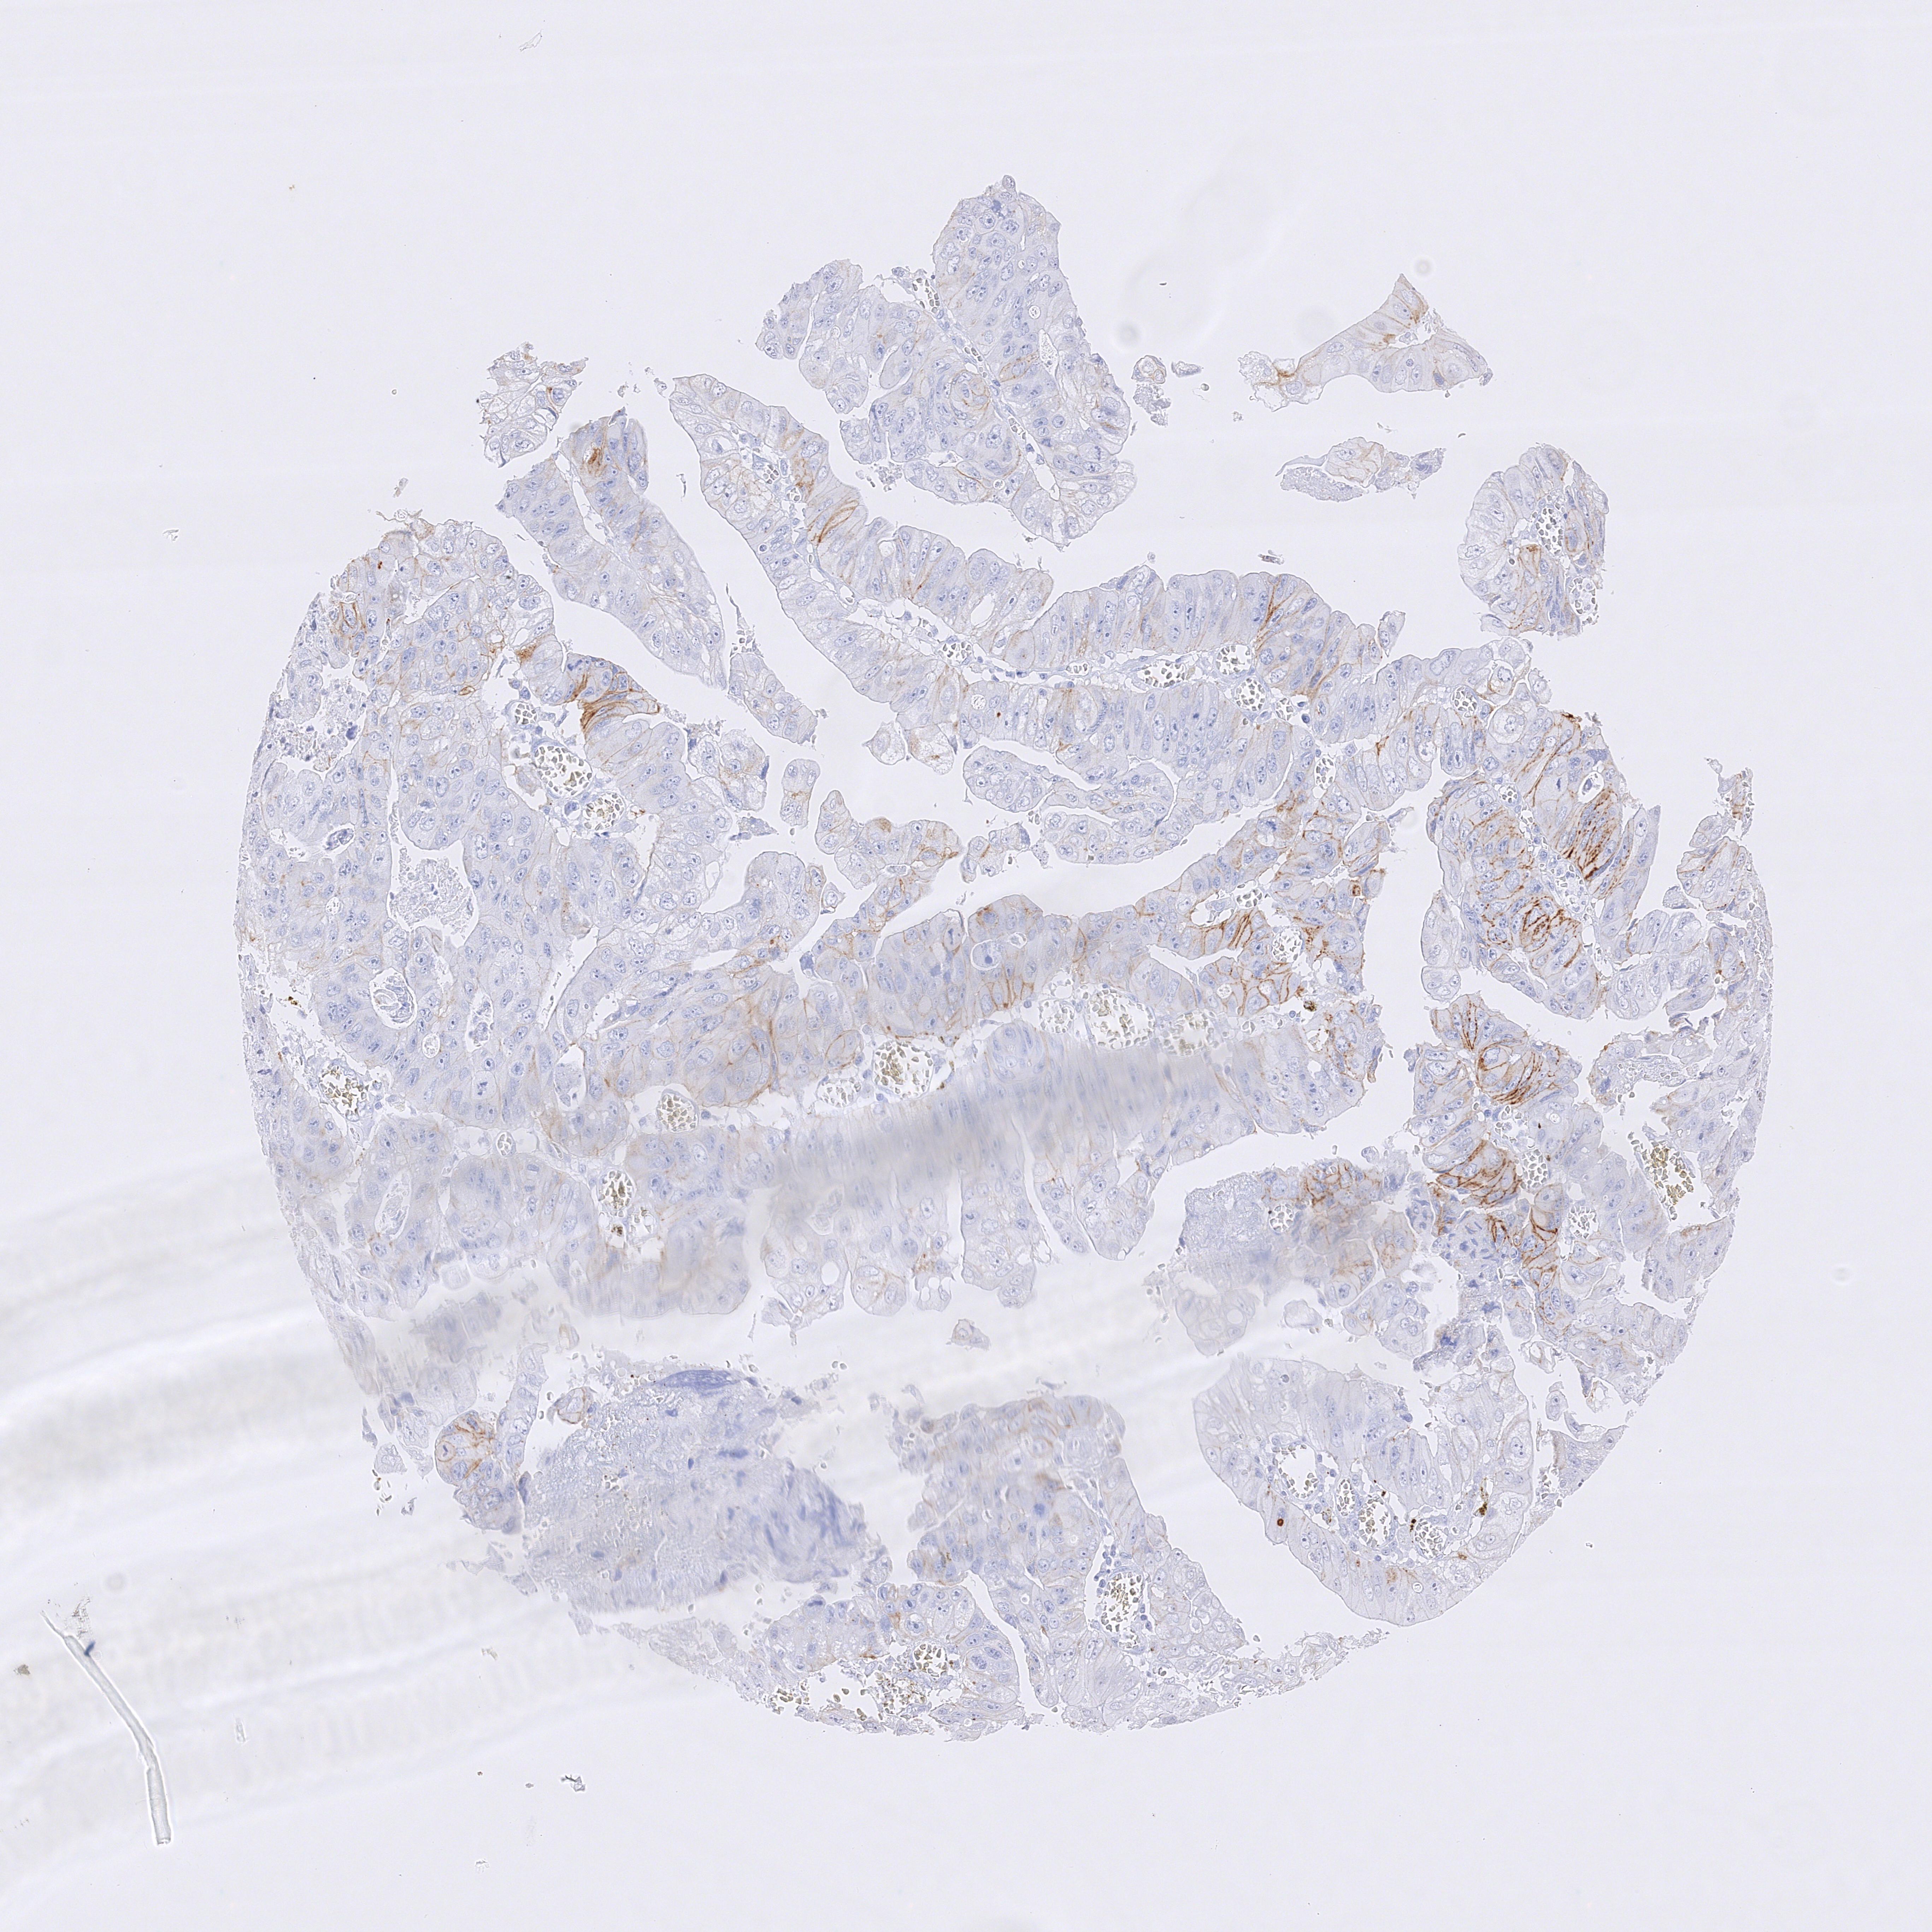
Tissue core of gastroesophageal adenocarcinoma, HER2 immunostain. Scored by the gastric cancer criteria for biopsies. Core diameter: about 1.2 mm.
HER2 IHC score: 2+
Interpretation: equivocal
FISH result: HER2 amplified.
IHC 2+ with this result gives a final HER2 status of positive.